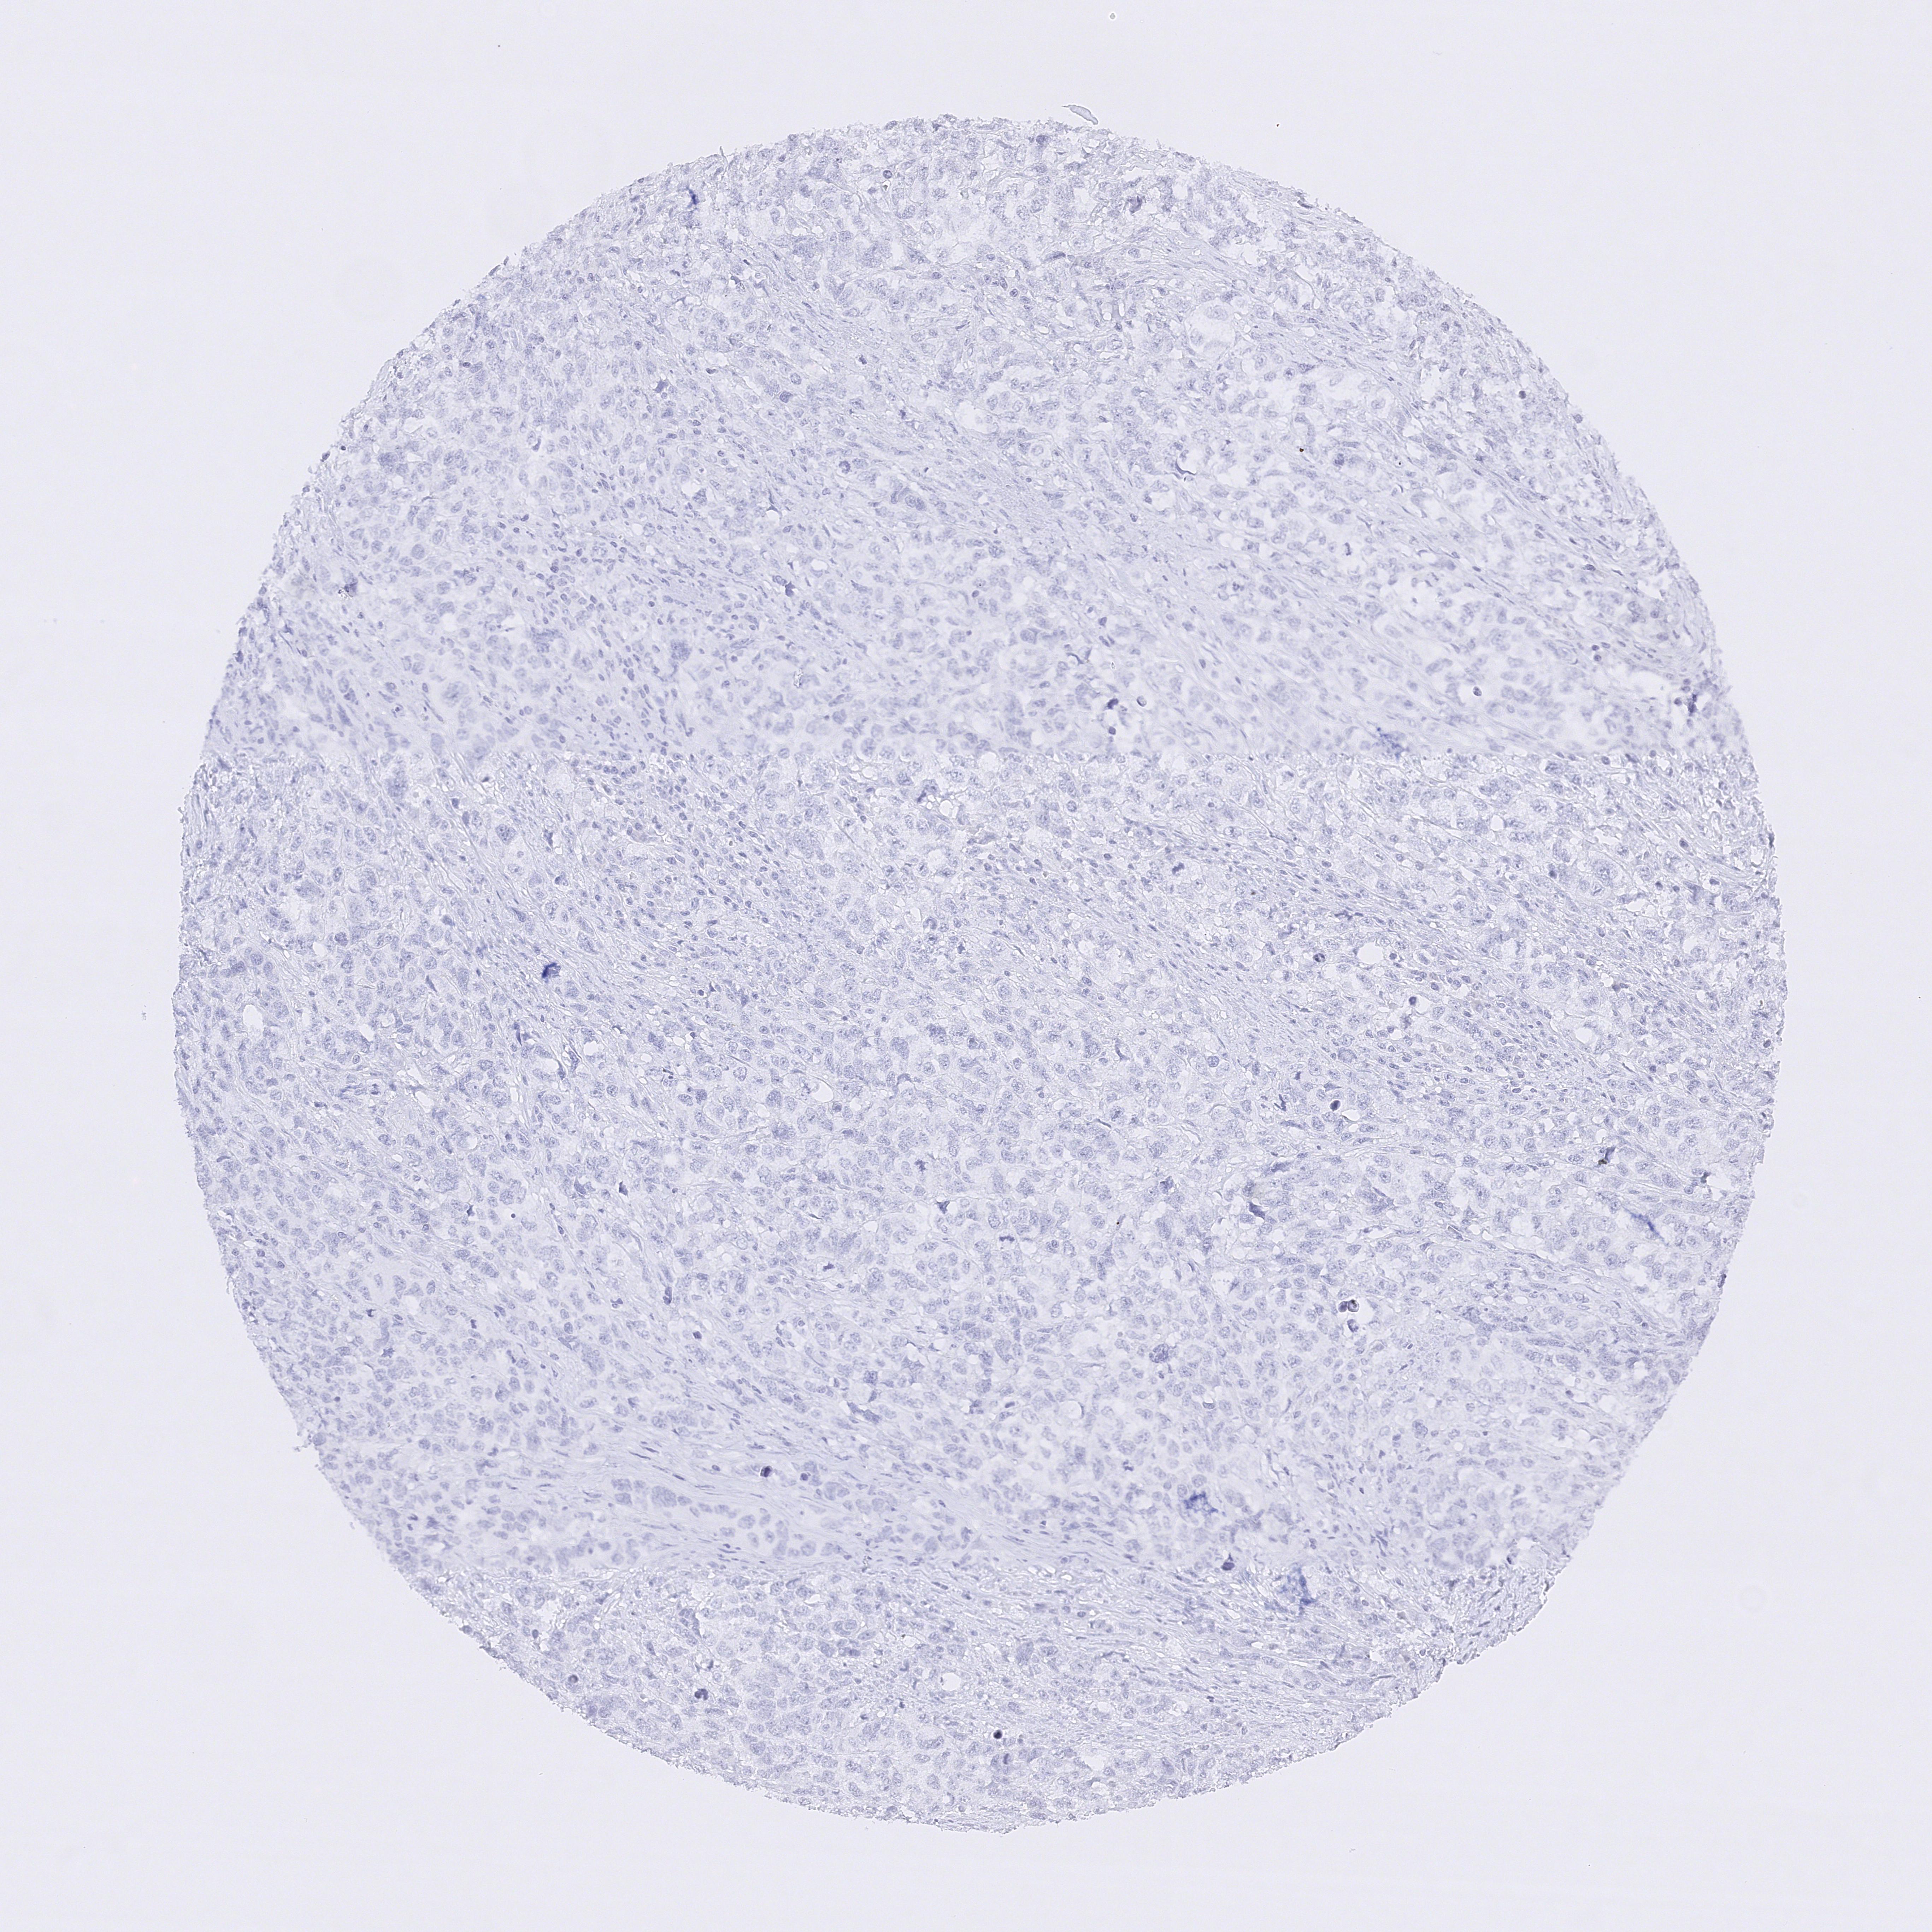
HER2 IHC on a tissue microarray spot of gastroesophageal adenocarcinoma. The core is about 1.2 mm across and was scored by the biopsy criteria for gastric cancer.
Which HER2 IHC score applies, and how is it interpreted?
HER2 IHC score 0, defined as no group of 5 or more tumor cells with membrane staining. The result is negative.